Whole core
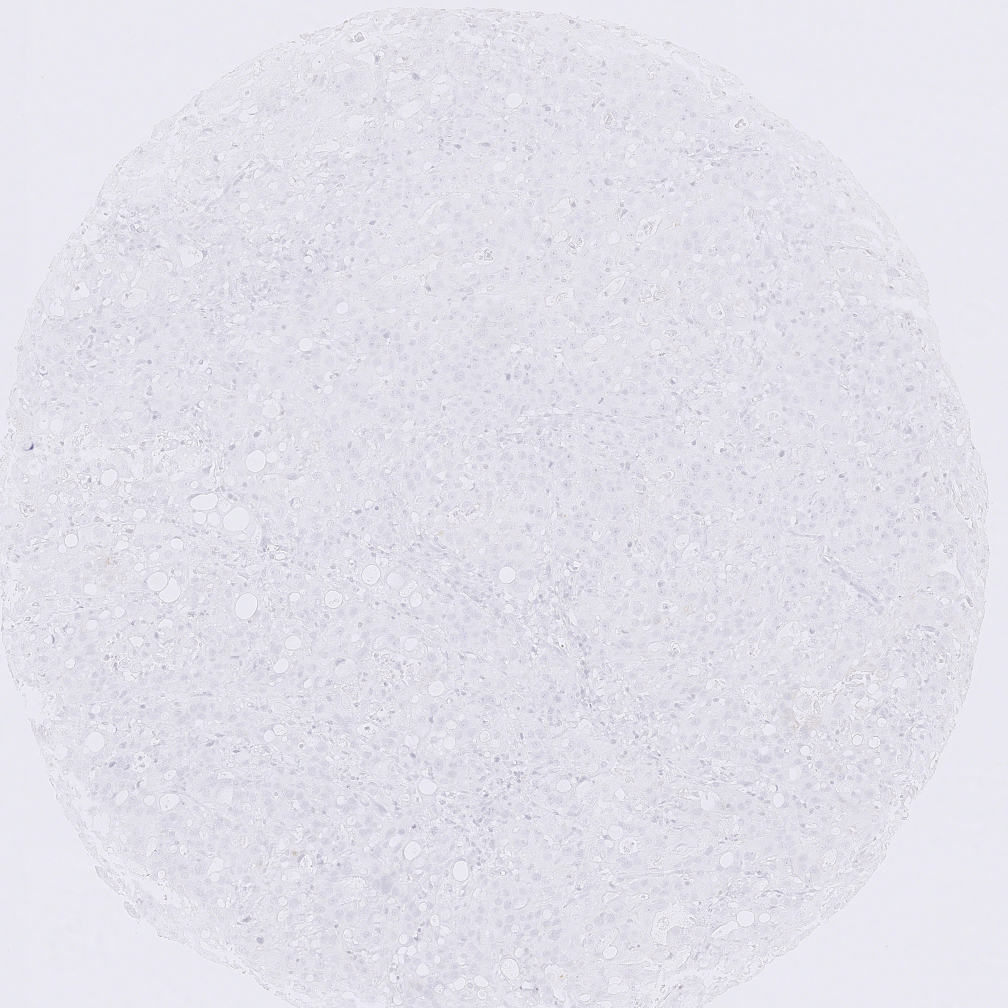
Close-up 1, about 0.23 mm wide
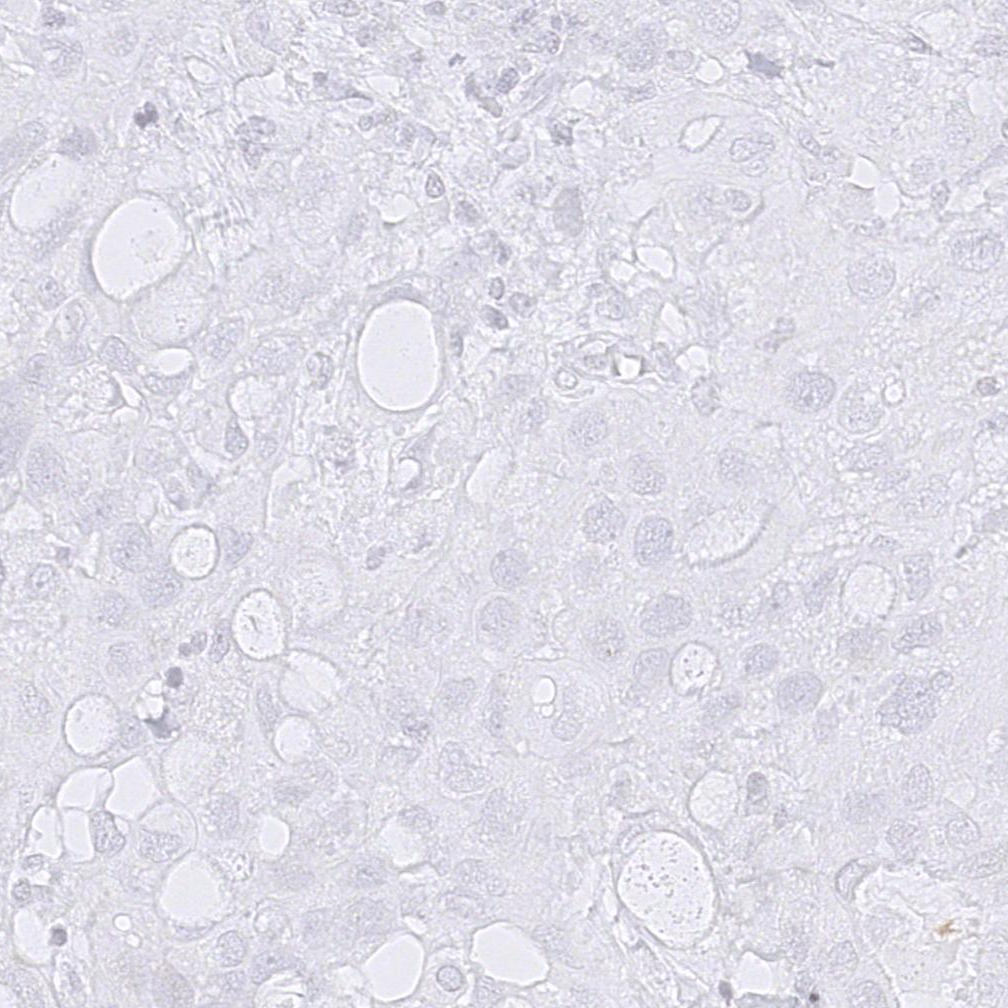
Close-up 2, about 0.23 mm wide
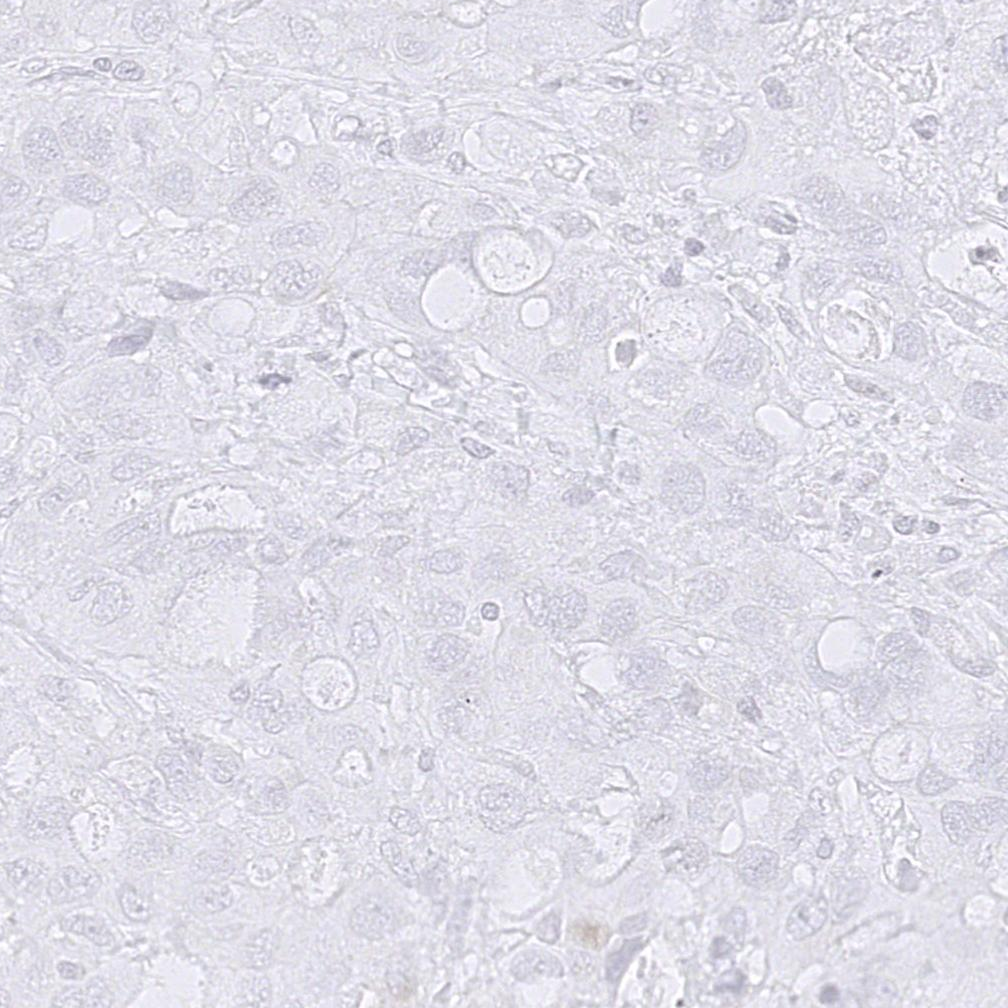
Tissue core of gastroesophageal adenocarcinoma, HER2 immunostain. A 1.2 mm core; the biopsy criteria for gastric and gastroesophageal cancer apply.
HER2 score: 0 (negative).